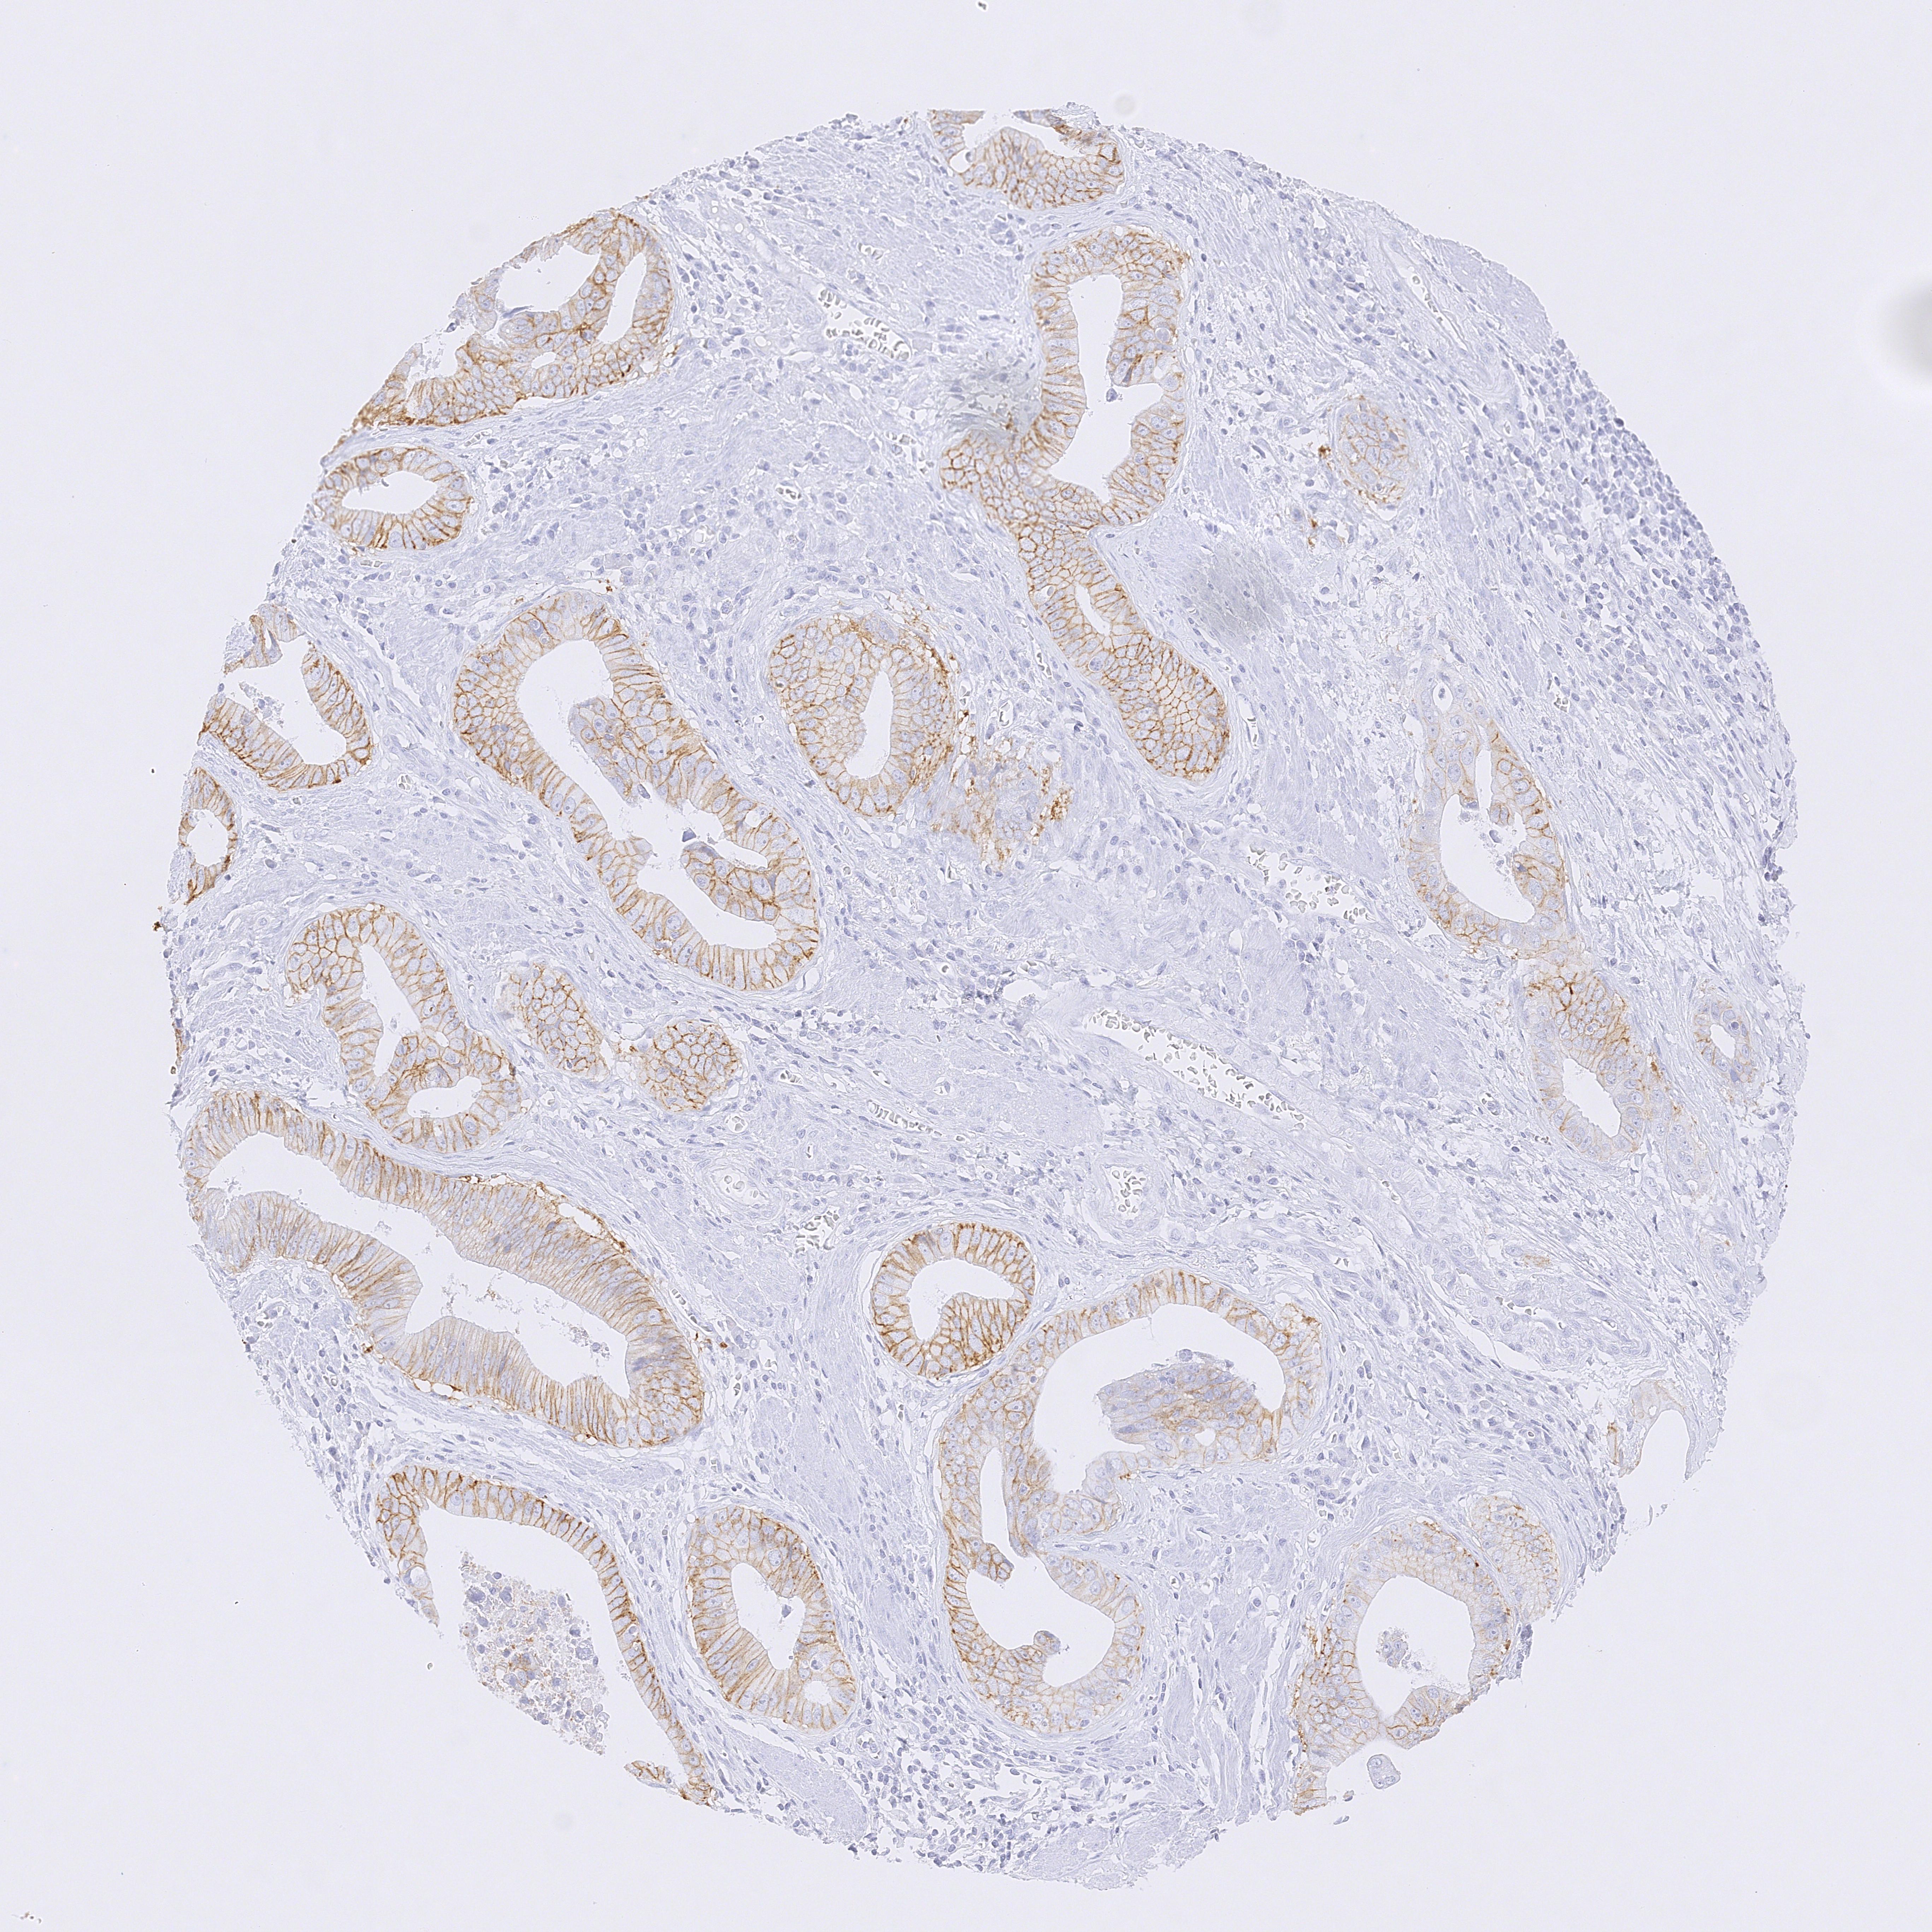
Gastroesophageal adenocarcinoma stained for HER2.
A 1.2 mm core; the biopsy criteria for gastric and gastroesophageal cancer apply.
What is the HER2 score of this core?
IHC score 2+, defined as a cluster of 5 or more tumor cells with weak to moderate membrane staining, complete, basolateral or lateral. The result is equivocal.
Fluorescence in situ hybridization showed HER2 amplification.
IHC 2+ with this result gives a final HER2 status of positive.